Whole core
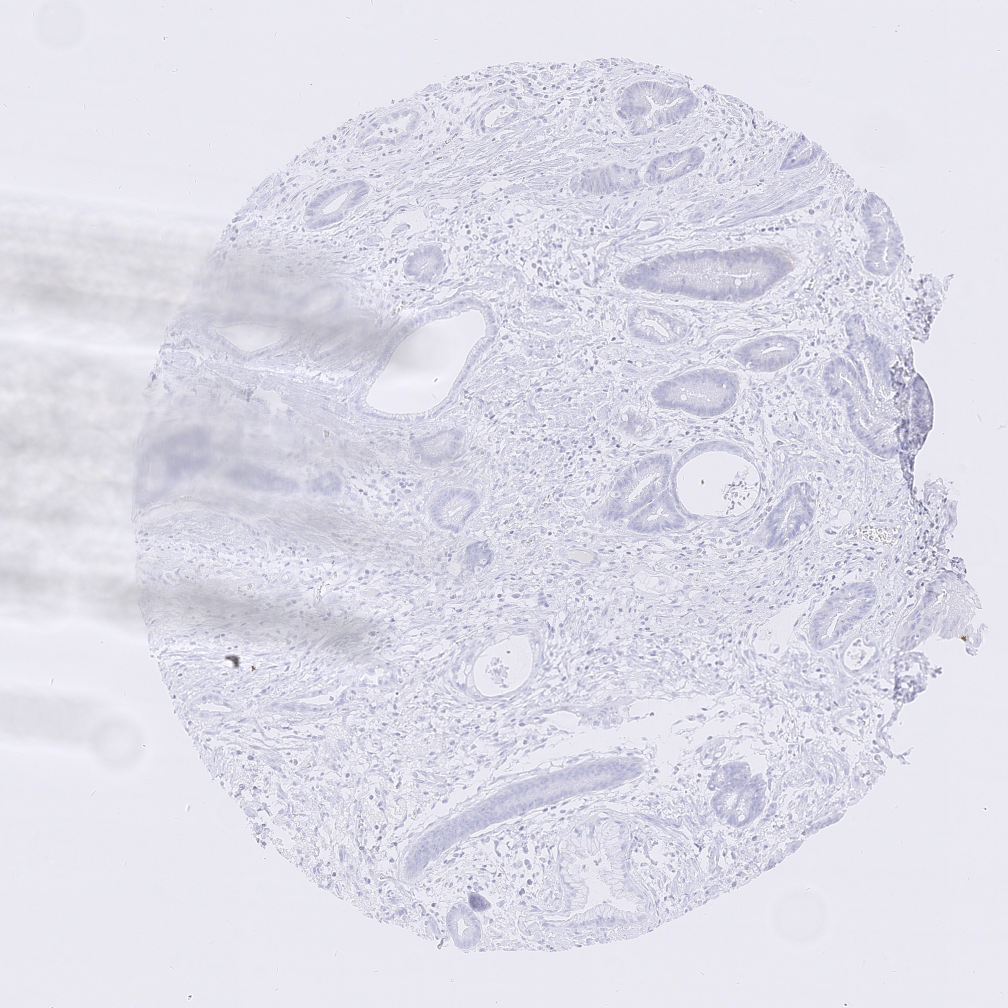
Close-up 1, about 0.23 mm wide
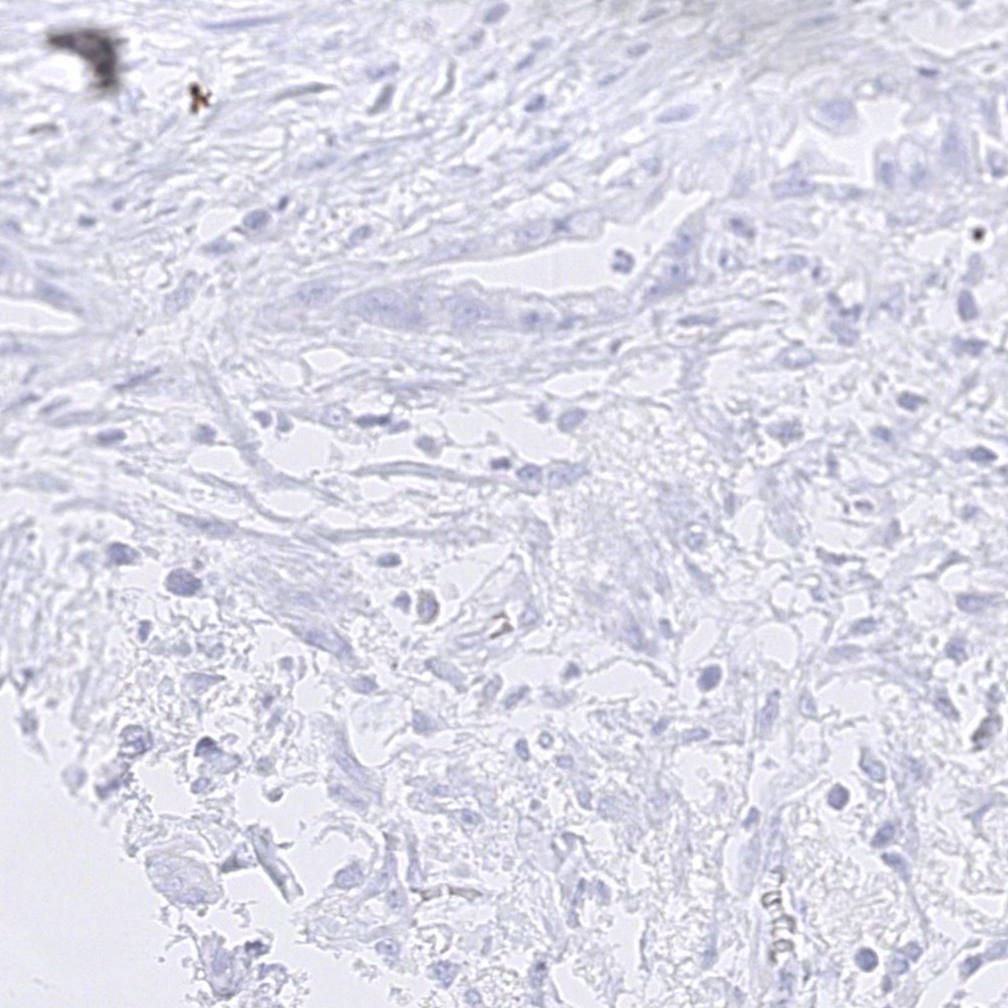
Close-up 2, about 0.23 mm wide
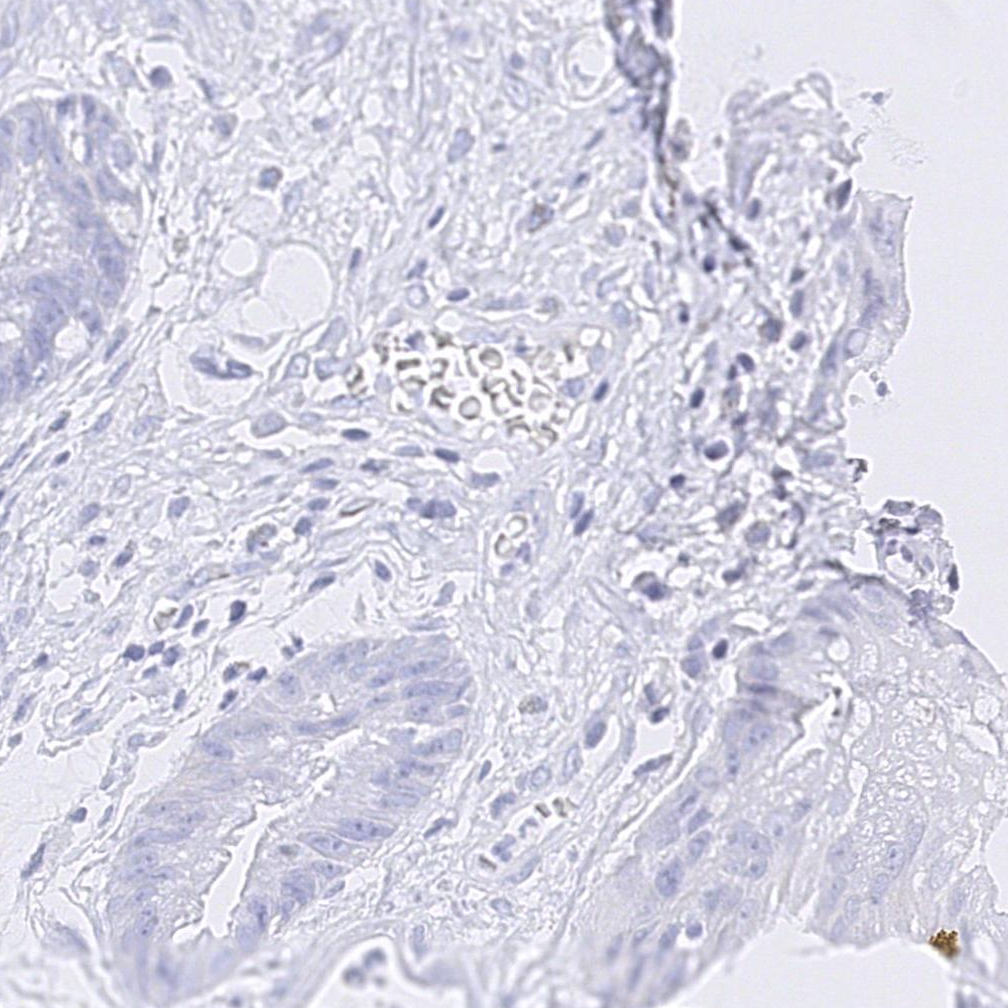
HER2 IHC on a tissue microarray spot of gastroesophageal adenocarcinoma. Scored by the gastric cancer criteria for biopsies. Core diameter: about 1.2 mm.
HER2 score 0, defined as no group of 5 or more tumor cells with membrane staining. The result is negative.